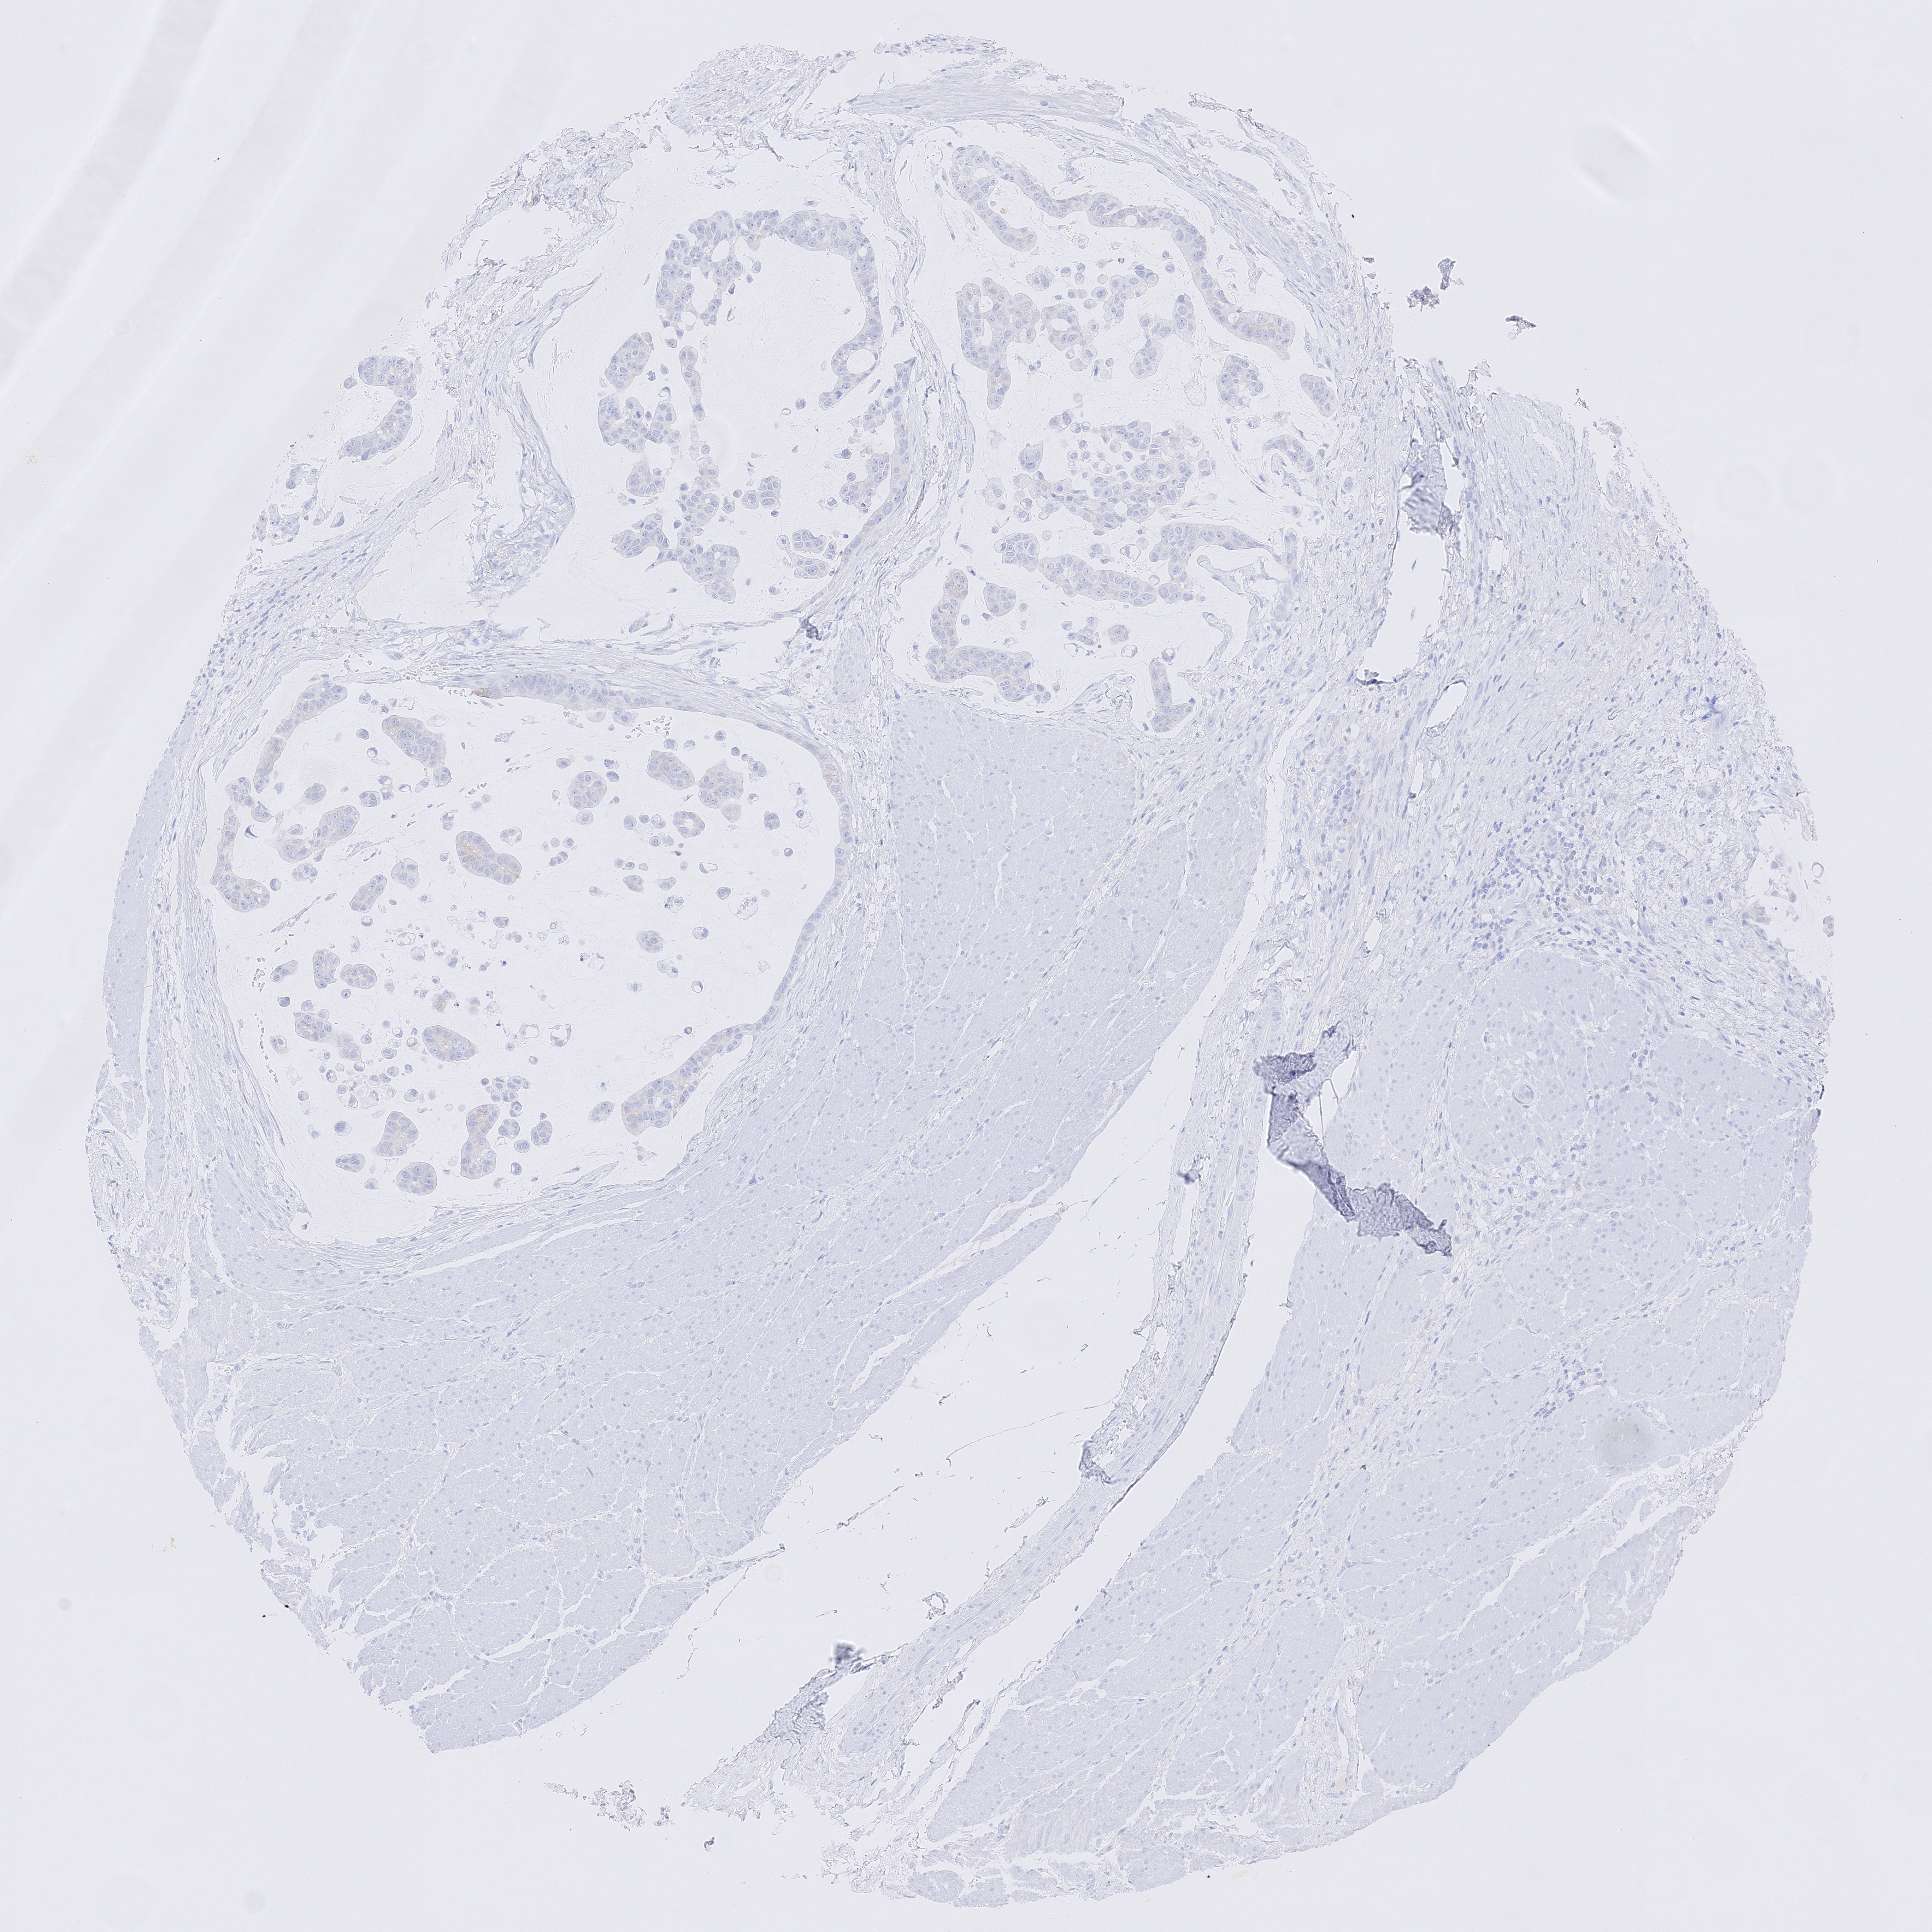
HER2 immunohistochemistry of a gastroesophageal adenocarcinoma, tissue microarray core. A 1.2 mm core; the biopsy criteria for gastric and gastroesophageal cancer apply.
This core's HER2 status is negative.